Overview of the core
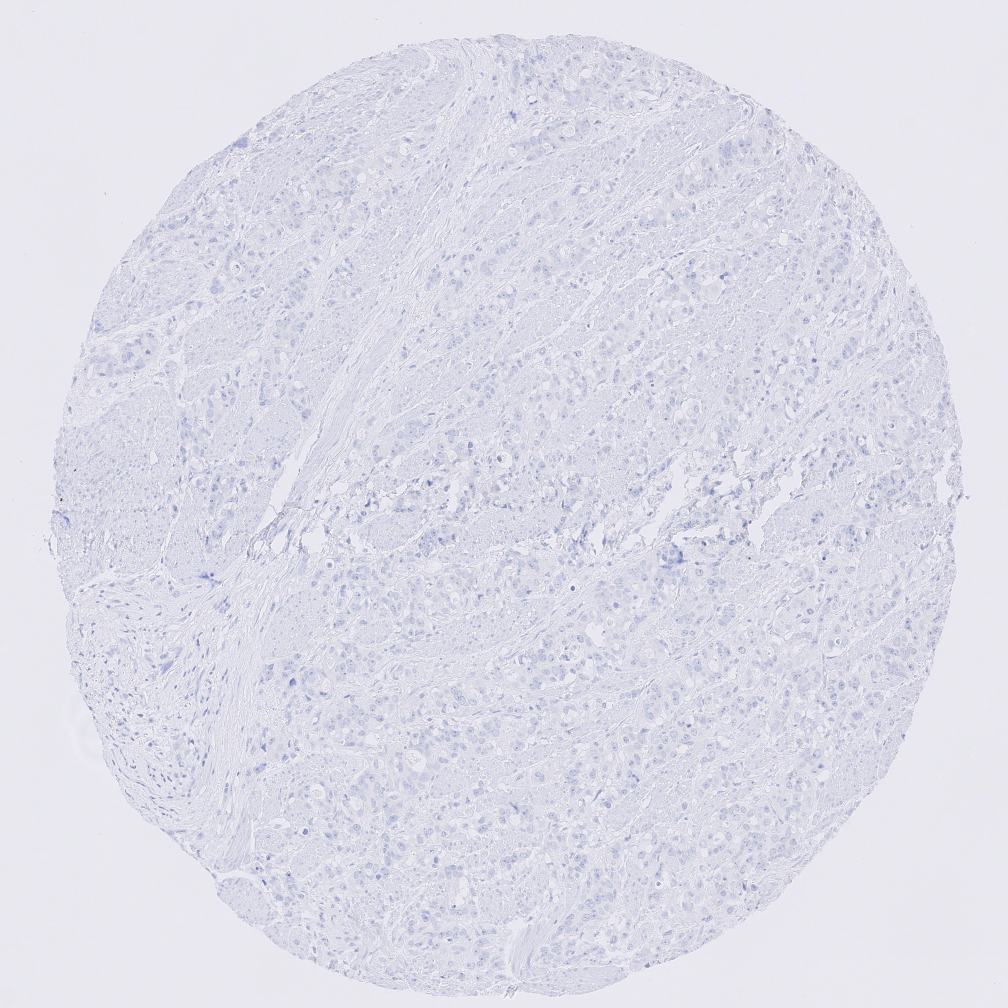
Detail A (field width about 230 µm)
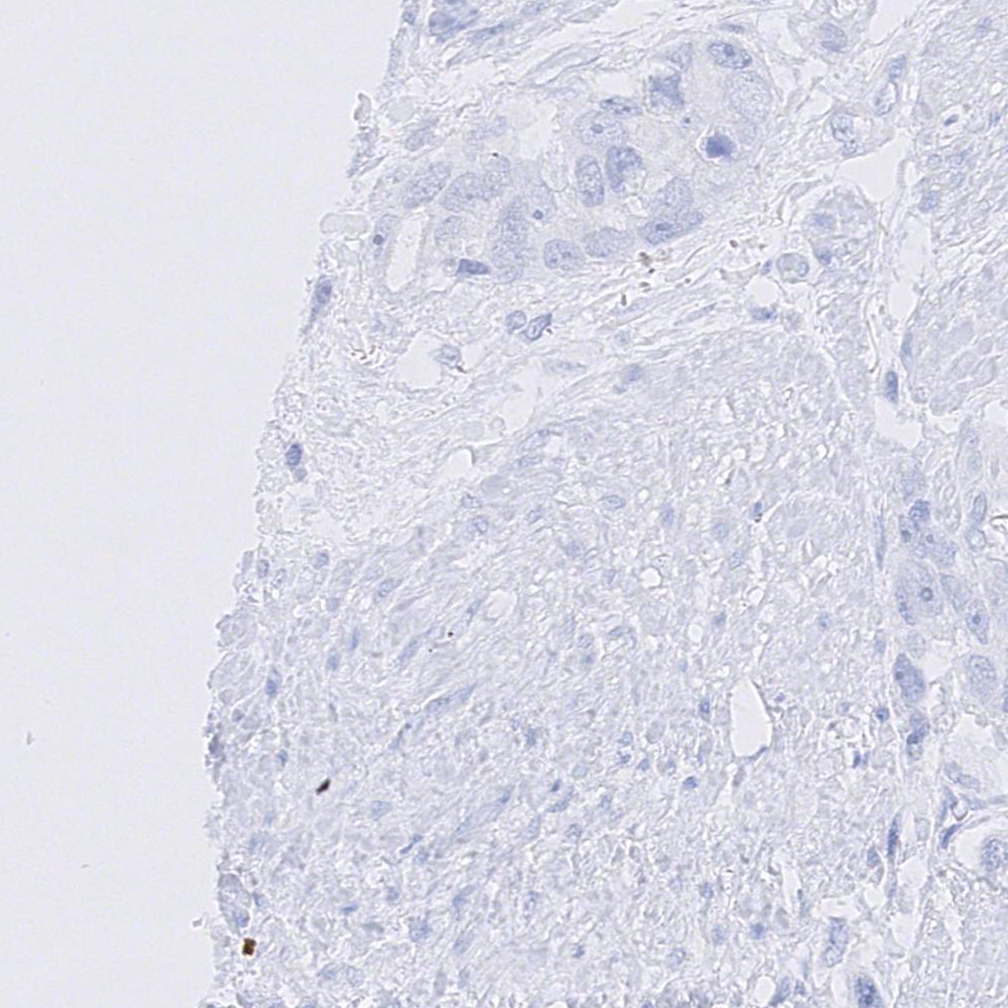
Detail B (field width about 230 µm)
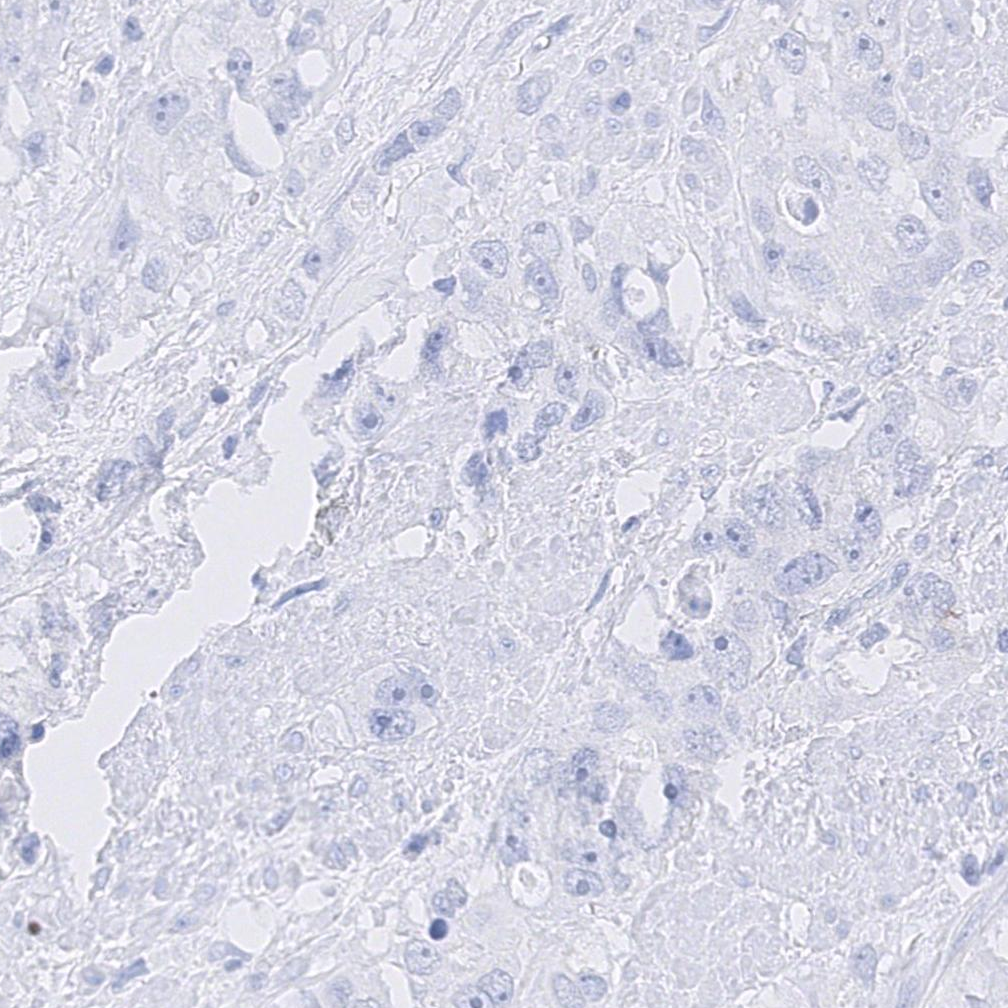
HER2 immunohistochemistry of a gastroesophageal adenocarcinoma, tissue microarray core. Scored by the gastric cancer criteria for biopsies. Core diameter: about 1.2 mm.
IHC score 0, defined as no group of 5 or more tumor cells with membrane staining. The result is negative.